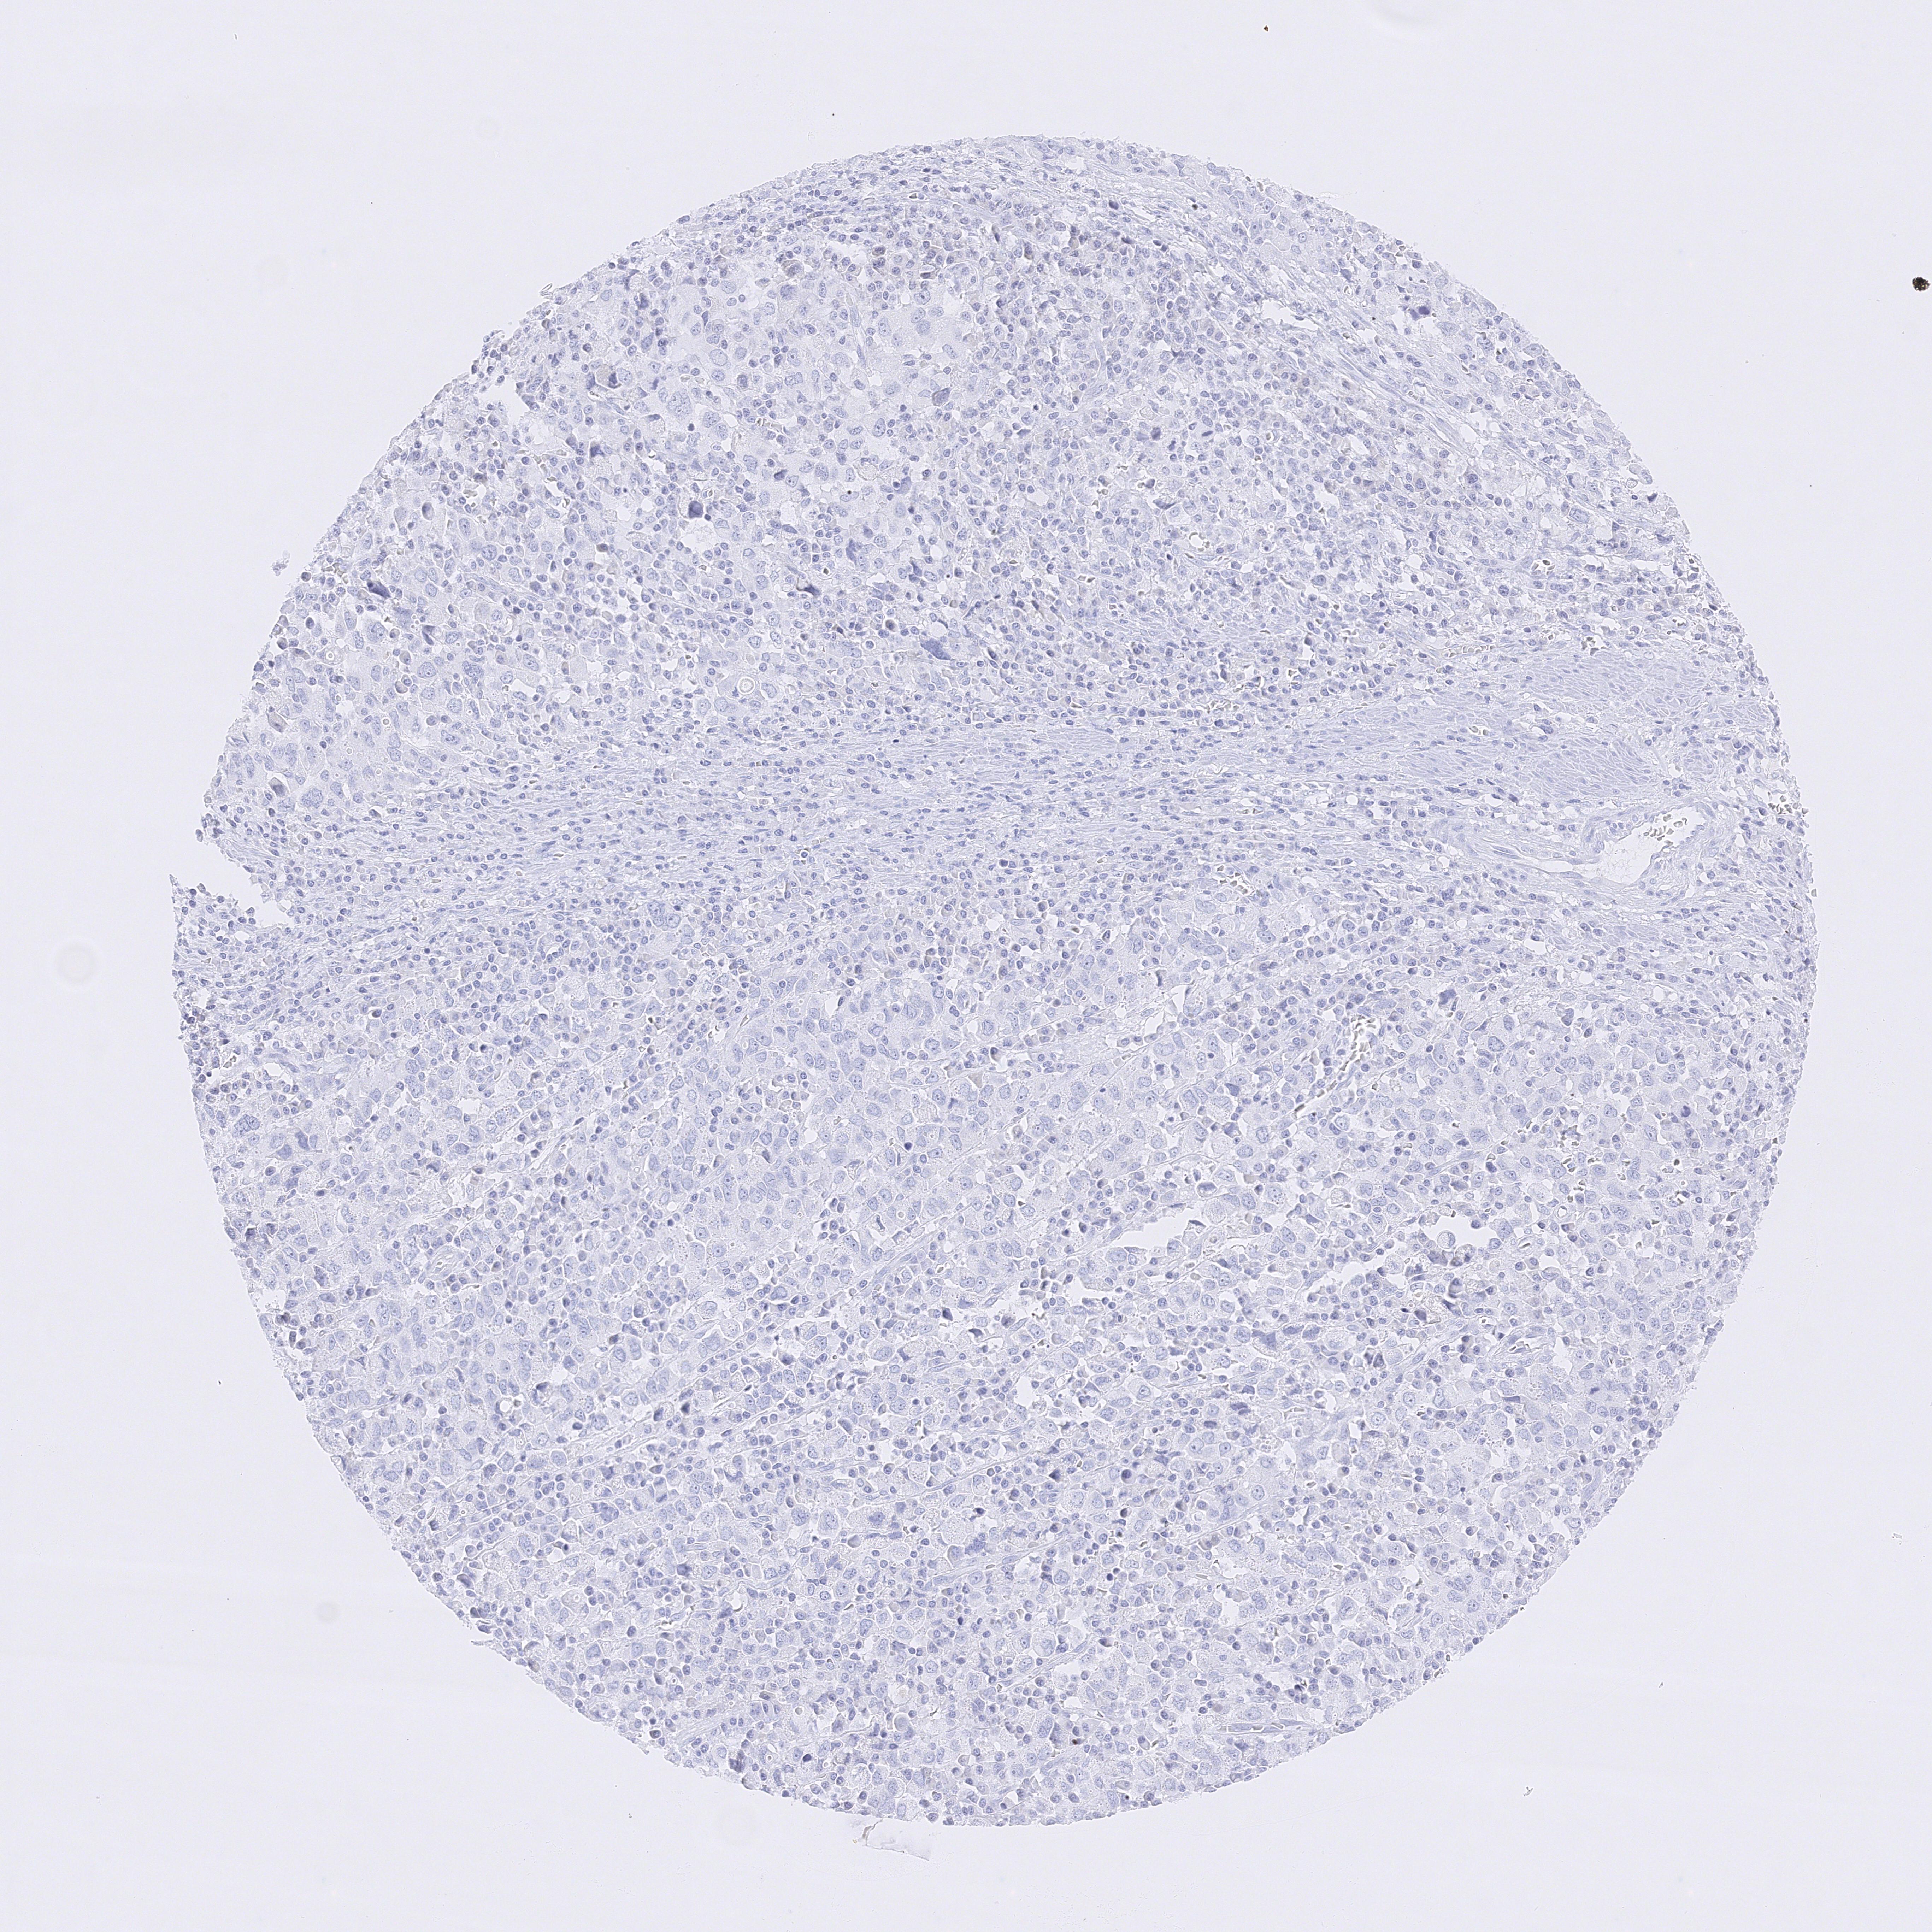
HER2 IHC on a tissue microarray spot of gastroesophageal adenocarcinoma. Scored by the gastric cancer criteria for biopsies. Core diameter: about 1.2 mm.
IHC score: 0
Interpretation: negative